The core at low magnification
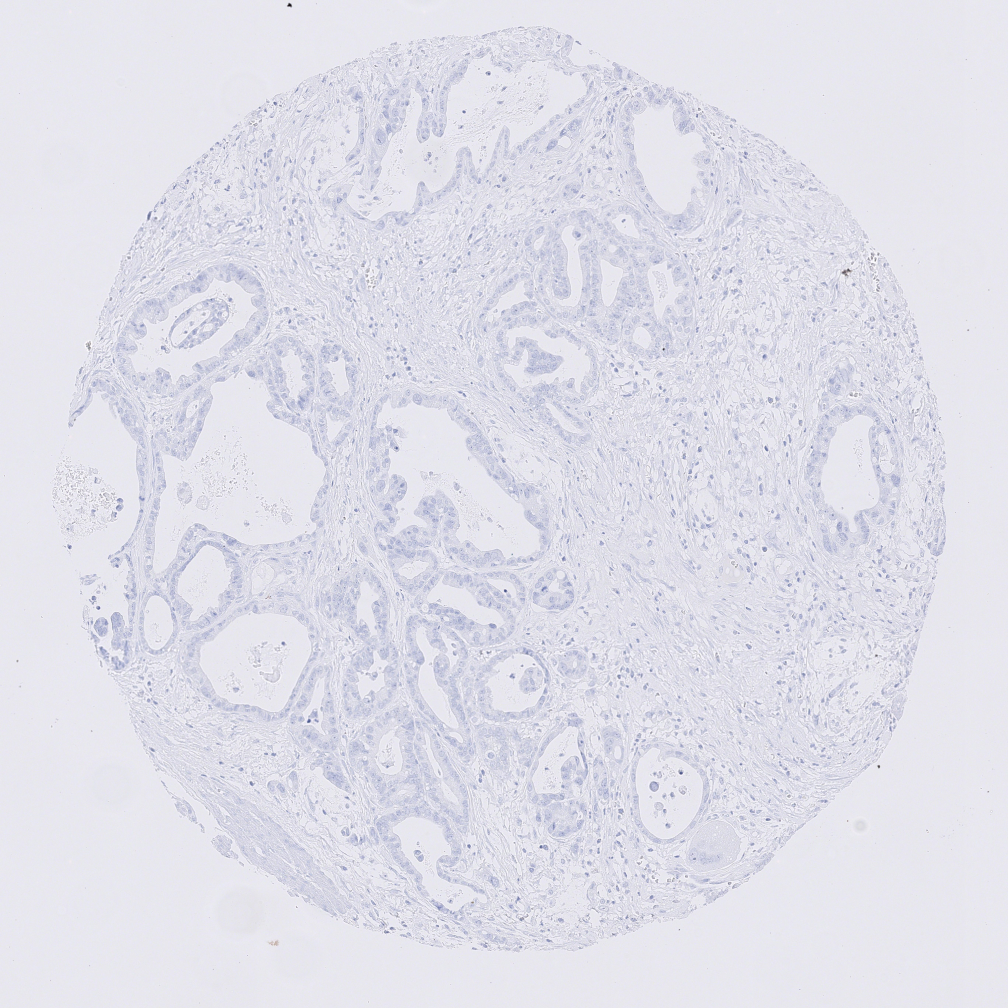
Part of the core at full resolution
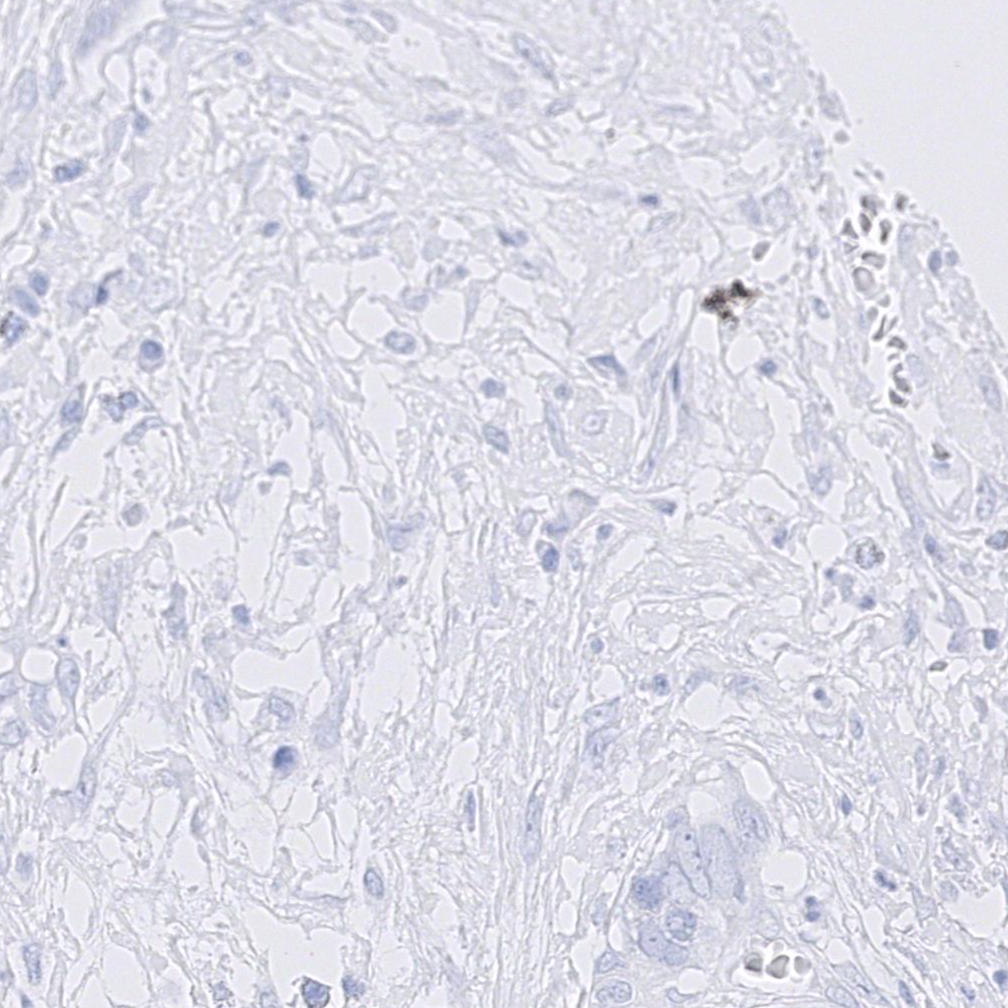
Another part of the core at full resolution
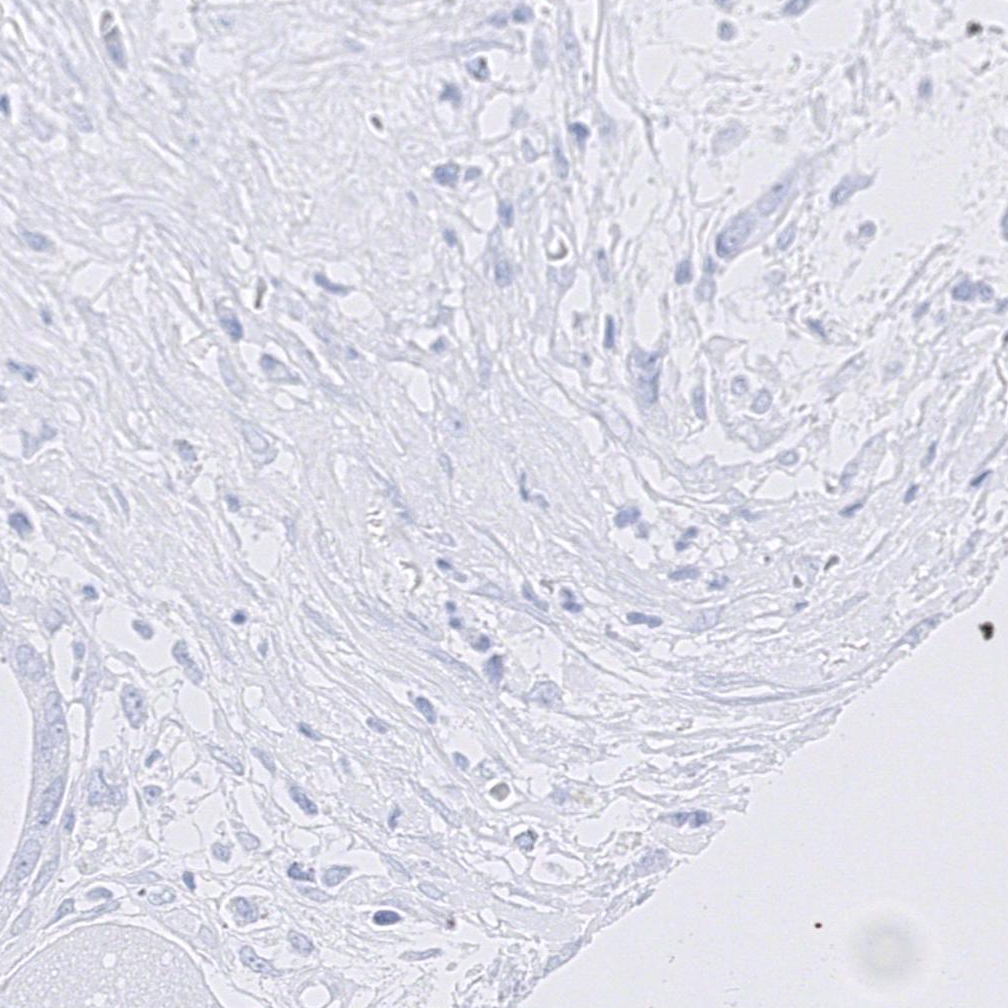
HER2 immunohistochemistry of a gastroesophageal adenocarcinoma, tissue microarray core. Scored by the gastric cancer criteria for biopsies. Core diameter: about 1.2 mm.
HER2 IHC score 0, defined as no group of 5 or more tumor cells with membrane staining. The result is negative.